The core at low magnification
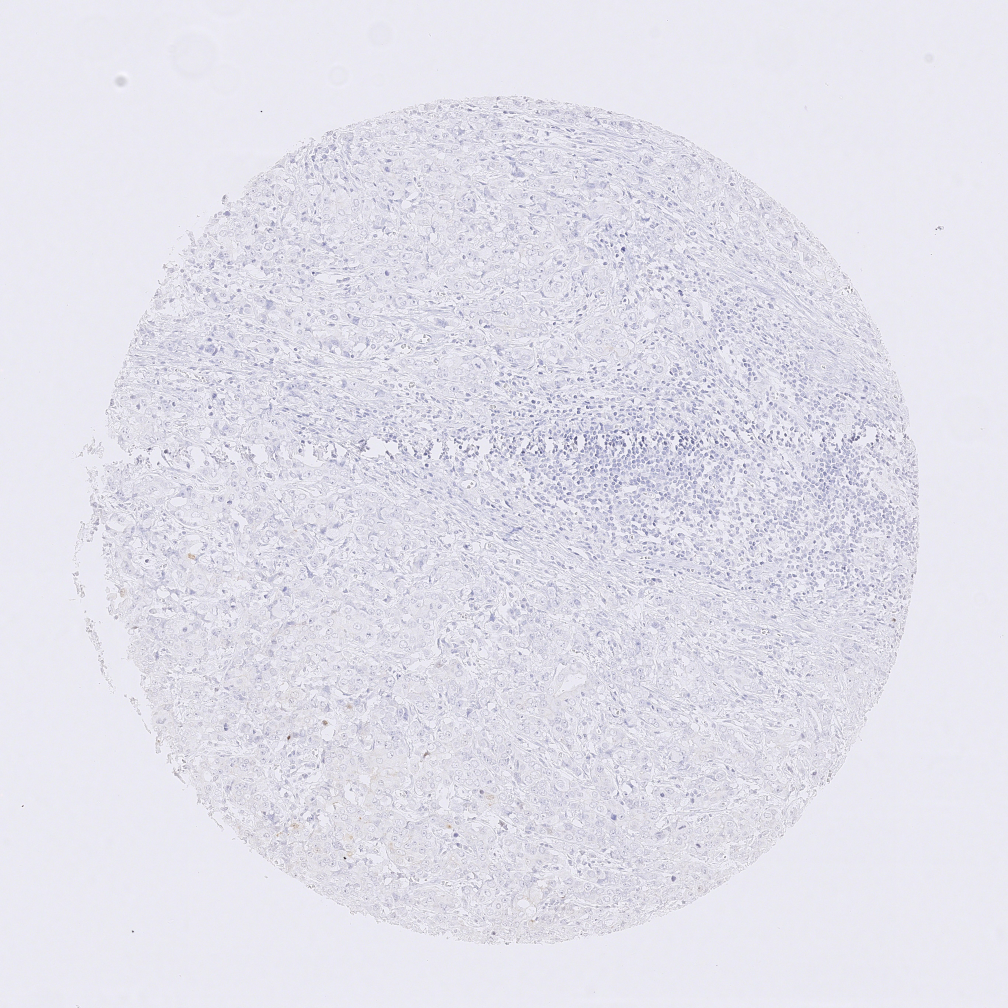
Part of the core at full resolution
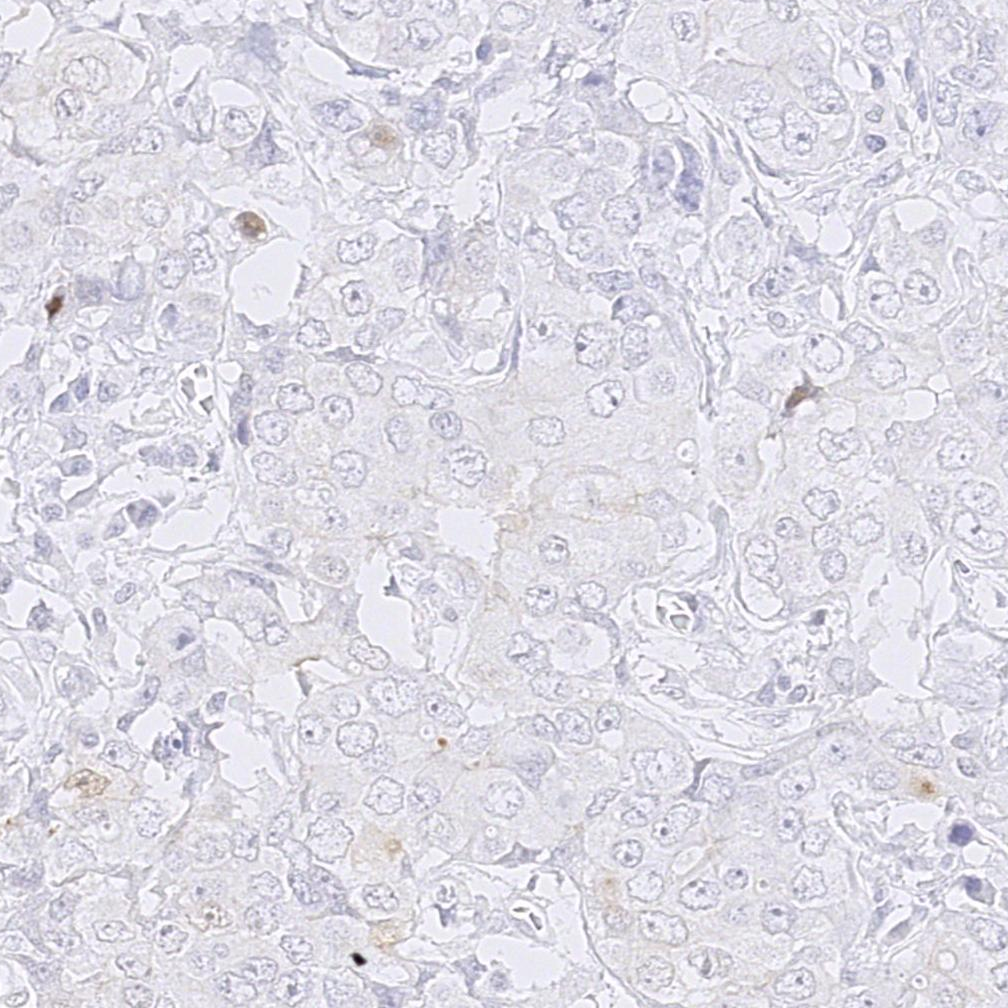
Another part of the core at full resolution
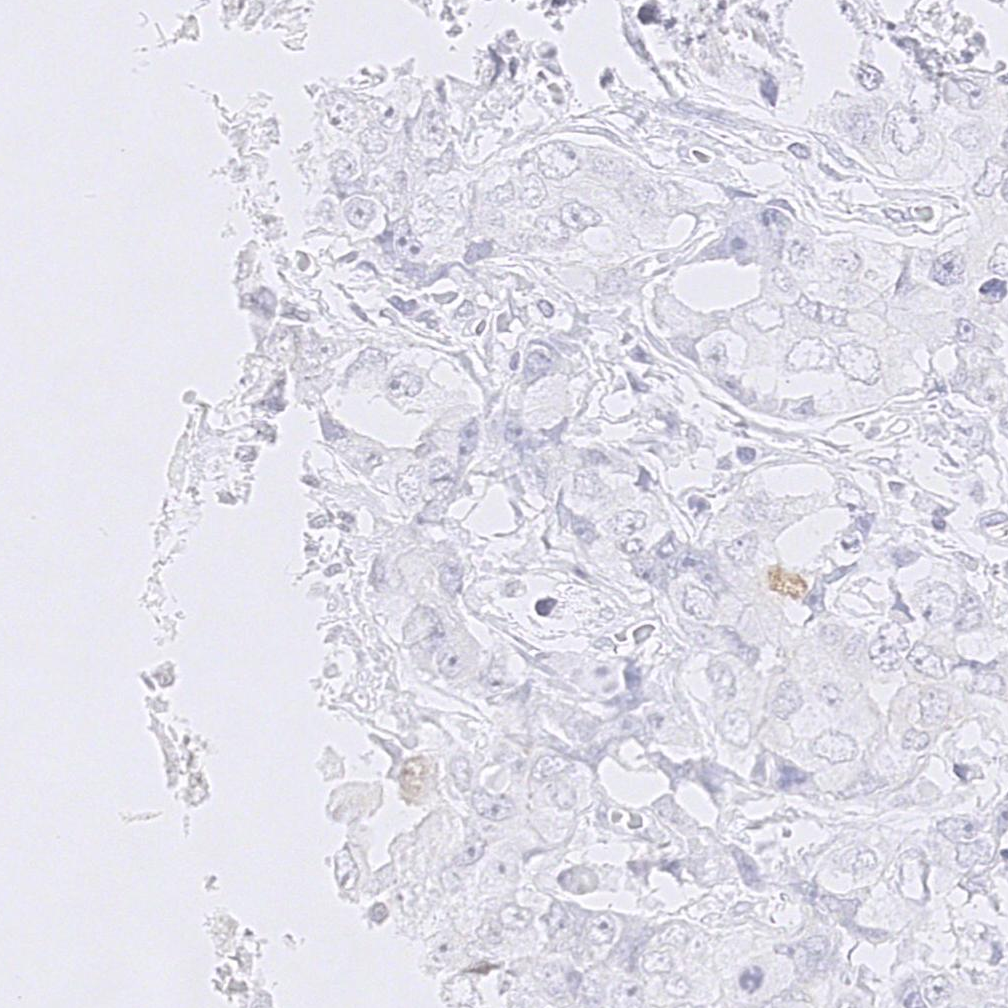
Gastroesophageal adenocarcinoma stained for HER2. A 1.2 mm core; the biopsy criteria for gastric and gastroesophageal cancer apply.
Negative for HER2 by immunohistochemistry (score 0).